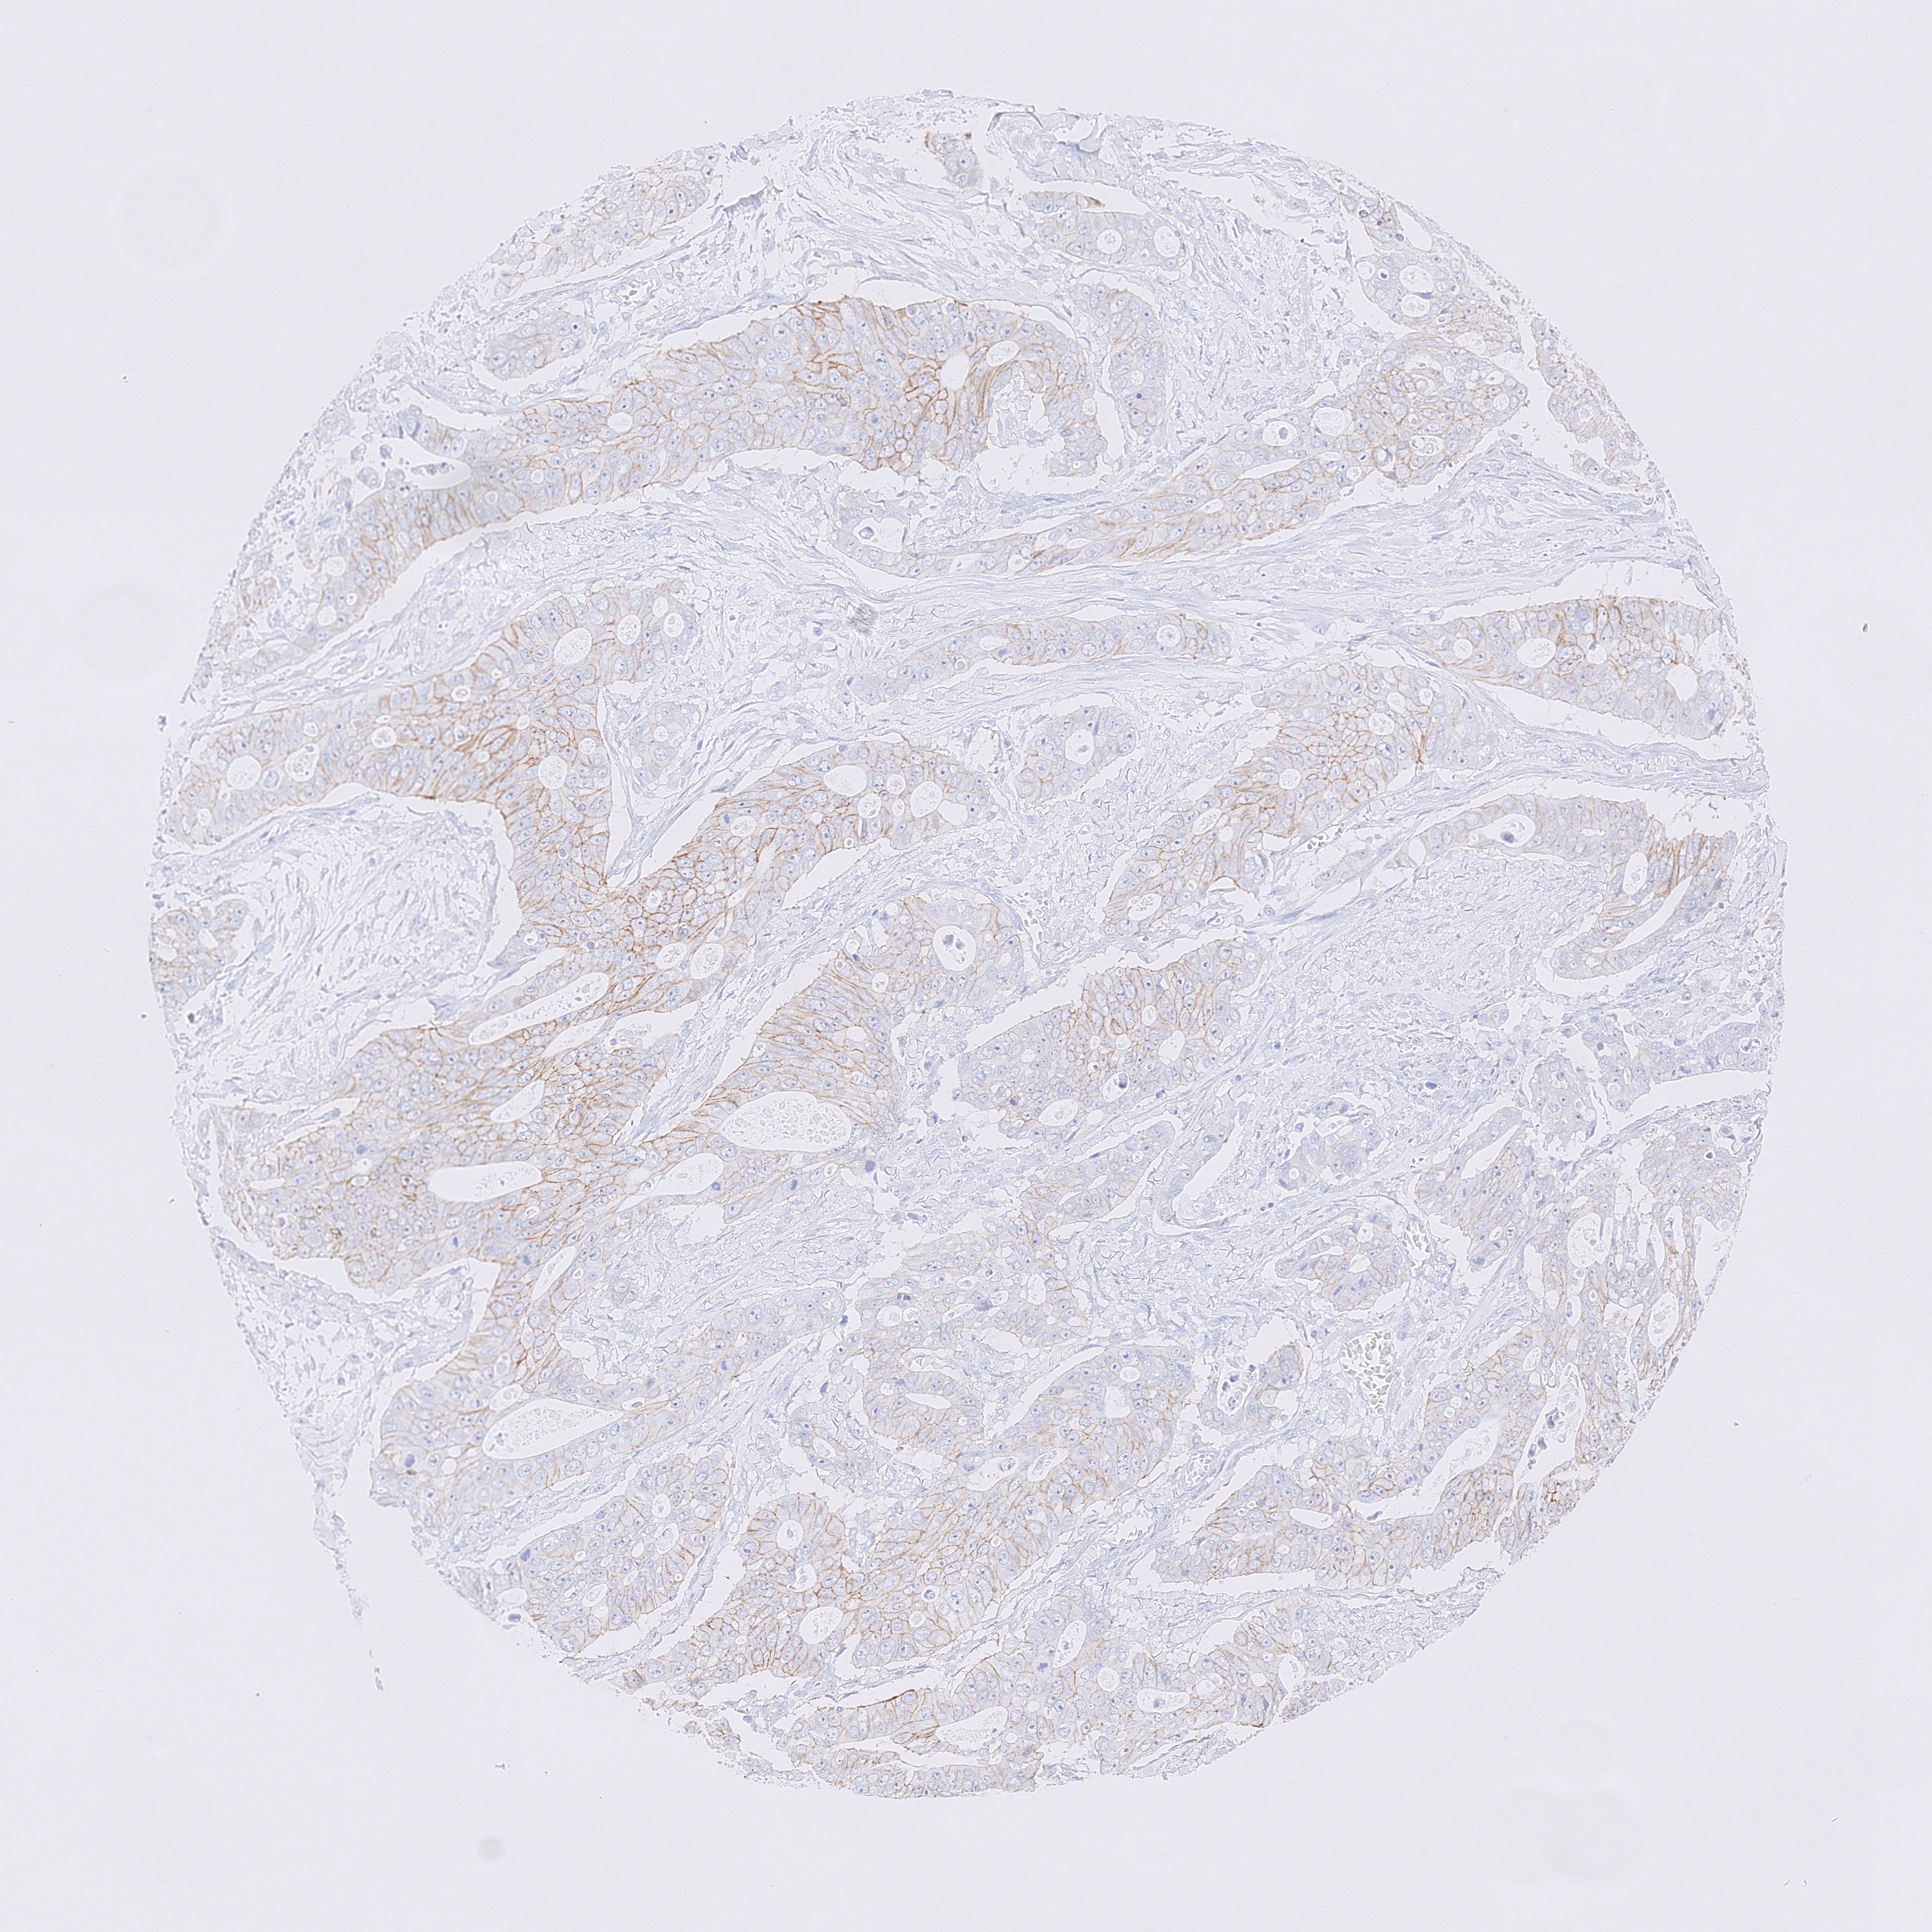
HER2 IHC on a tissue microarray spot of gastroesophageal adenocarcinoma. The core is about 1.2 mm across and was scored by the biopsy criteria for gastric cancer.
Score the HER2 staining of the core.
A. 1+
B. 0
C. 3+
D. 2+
D. 2+
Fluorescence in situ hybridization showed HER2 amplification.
The final HER2 status is positive.